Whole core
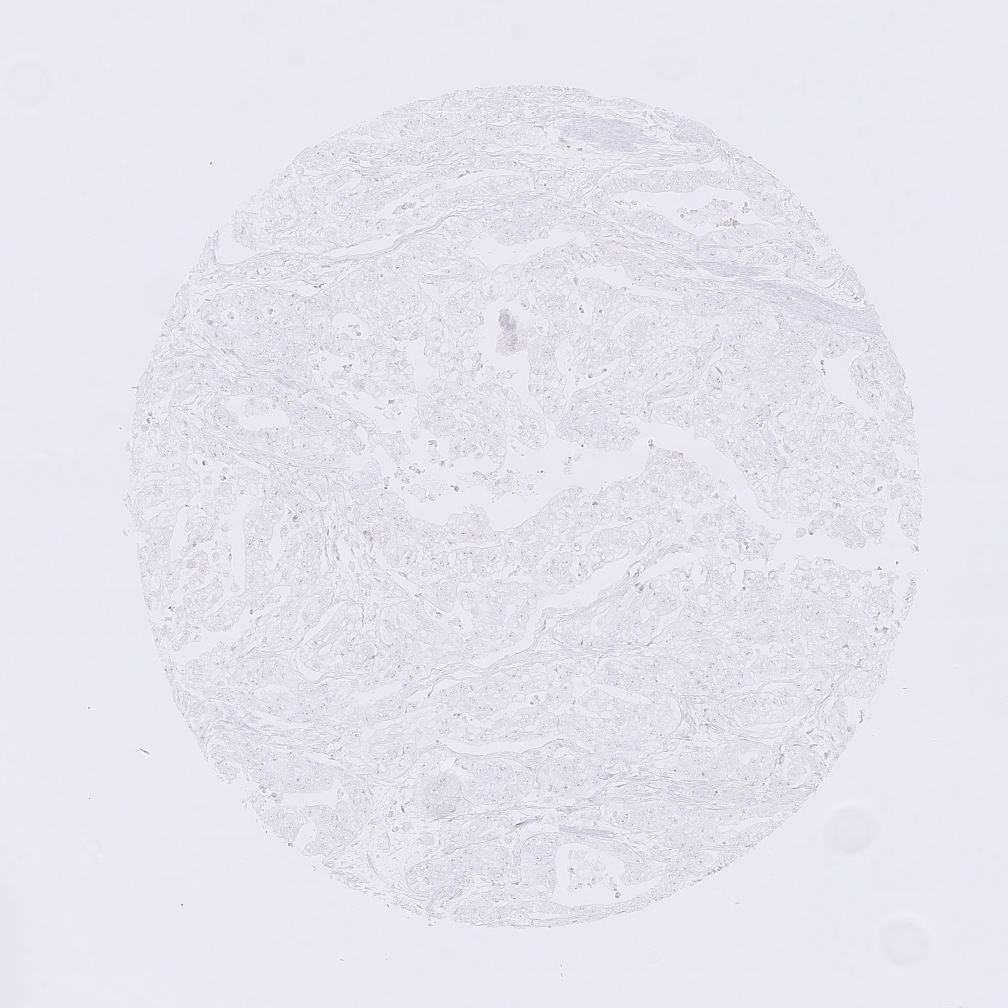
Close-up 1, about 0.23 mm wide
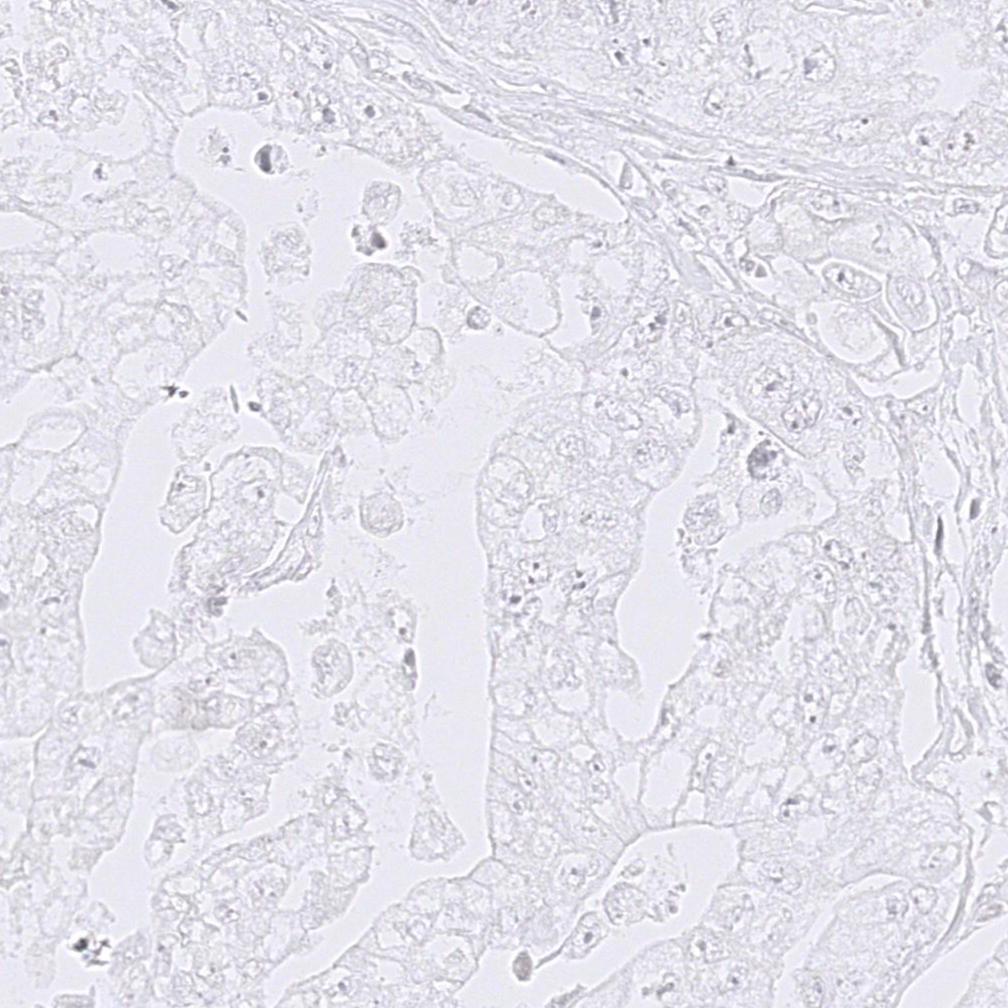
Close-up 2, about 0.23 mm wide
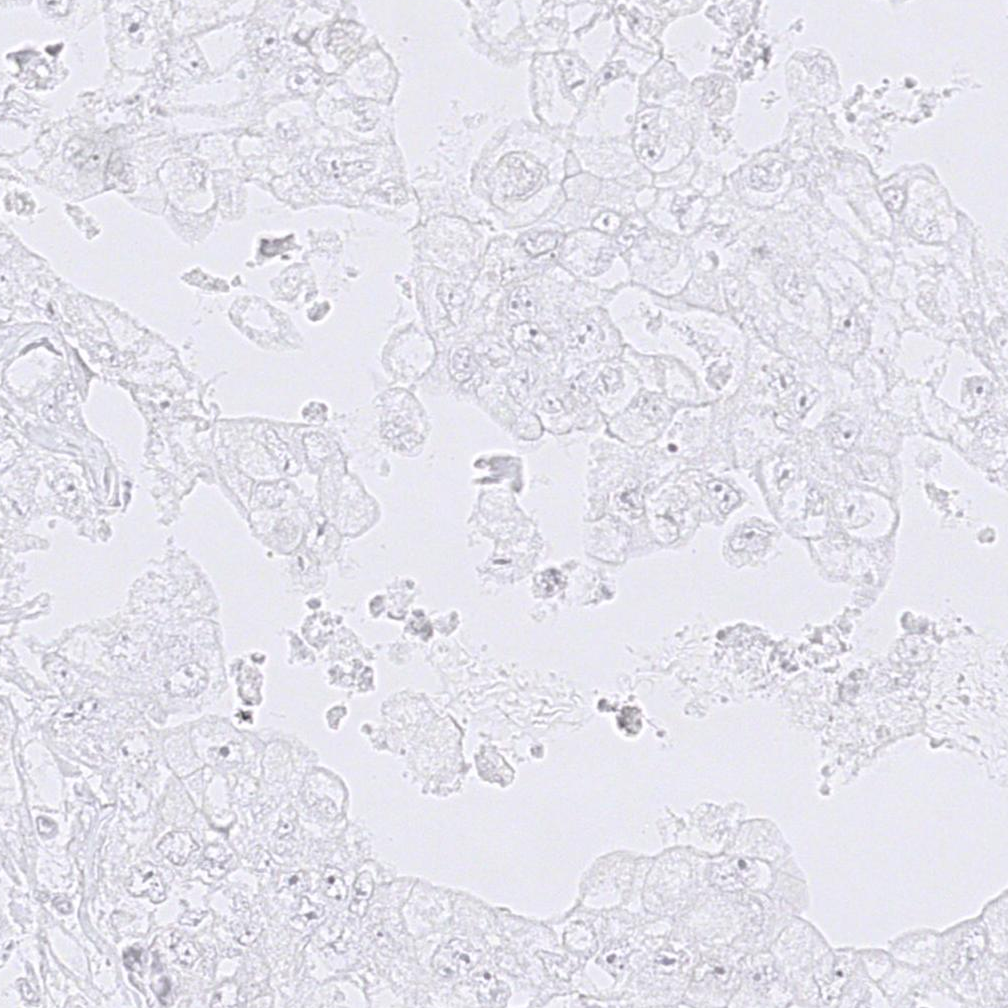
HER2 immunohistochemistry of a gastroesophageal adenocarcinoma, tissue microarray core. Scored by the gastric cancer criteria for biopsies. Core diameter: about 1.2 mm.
{"her2_score": "0", "interpretation": "negative"}